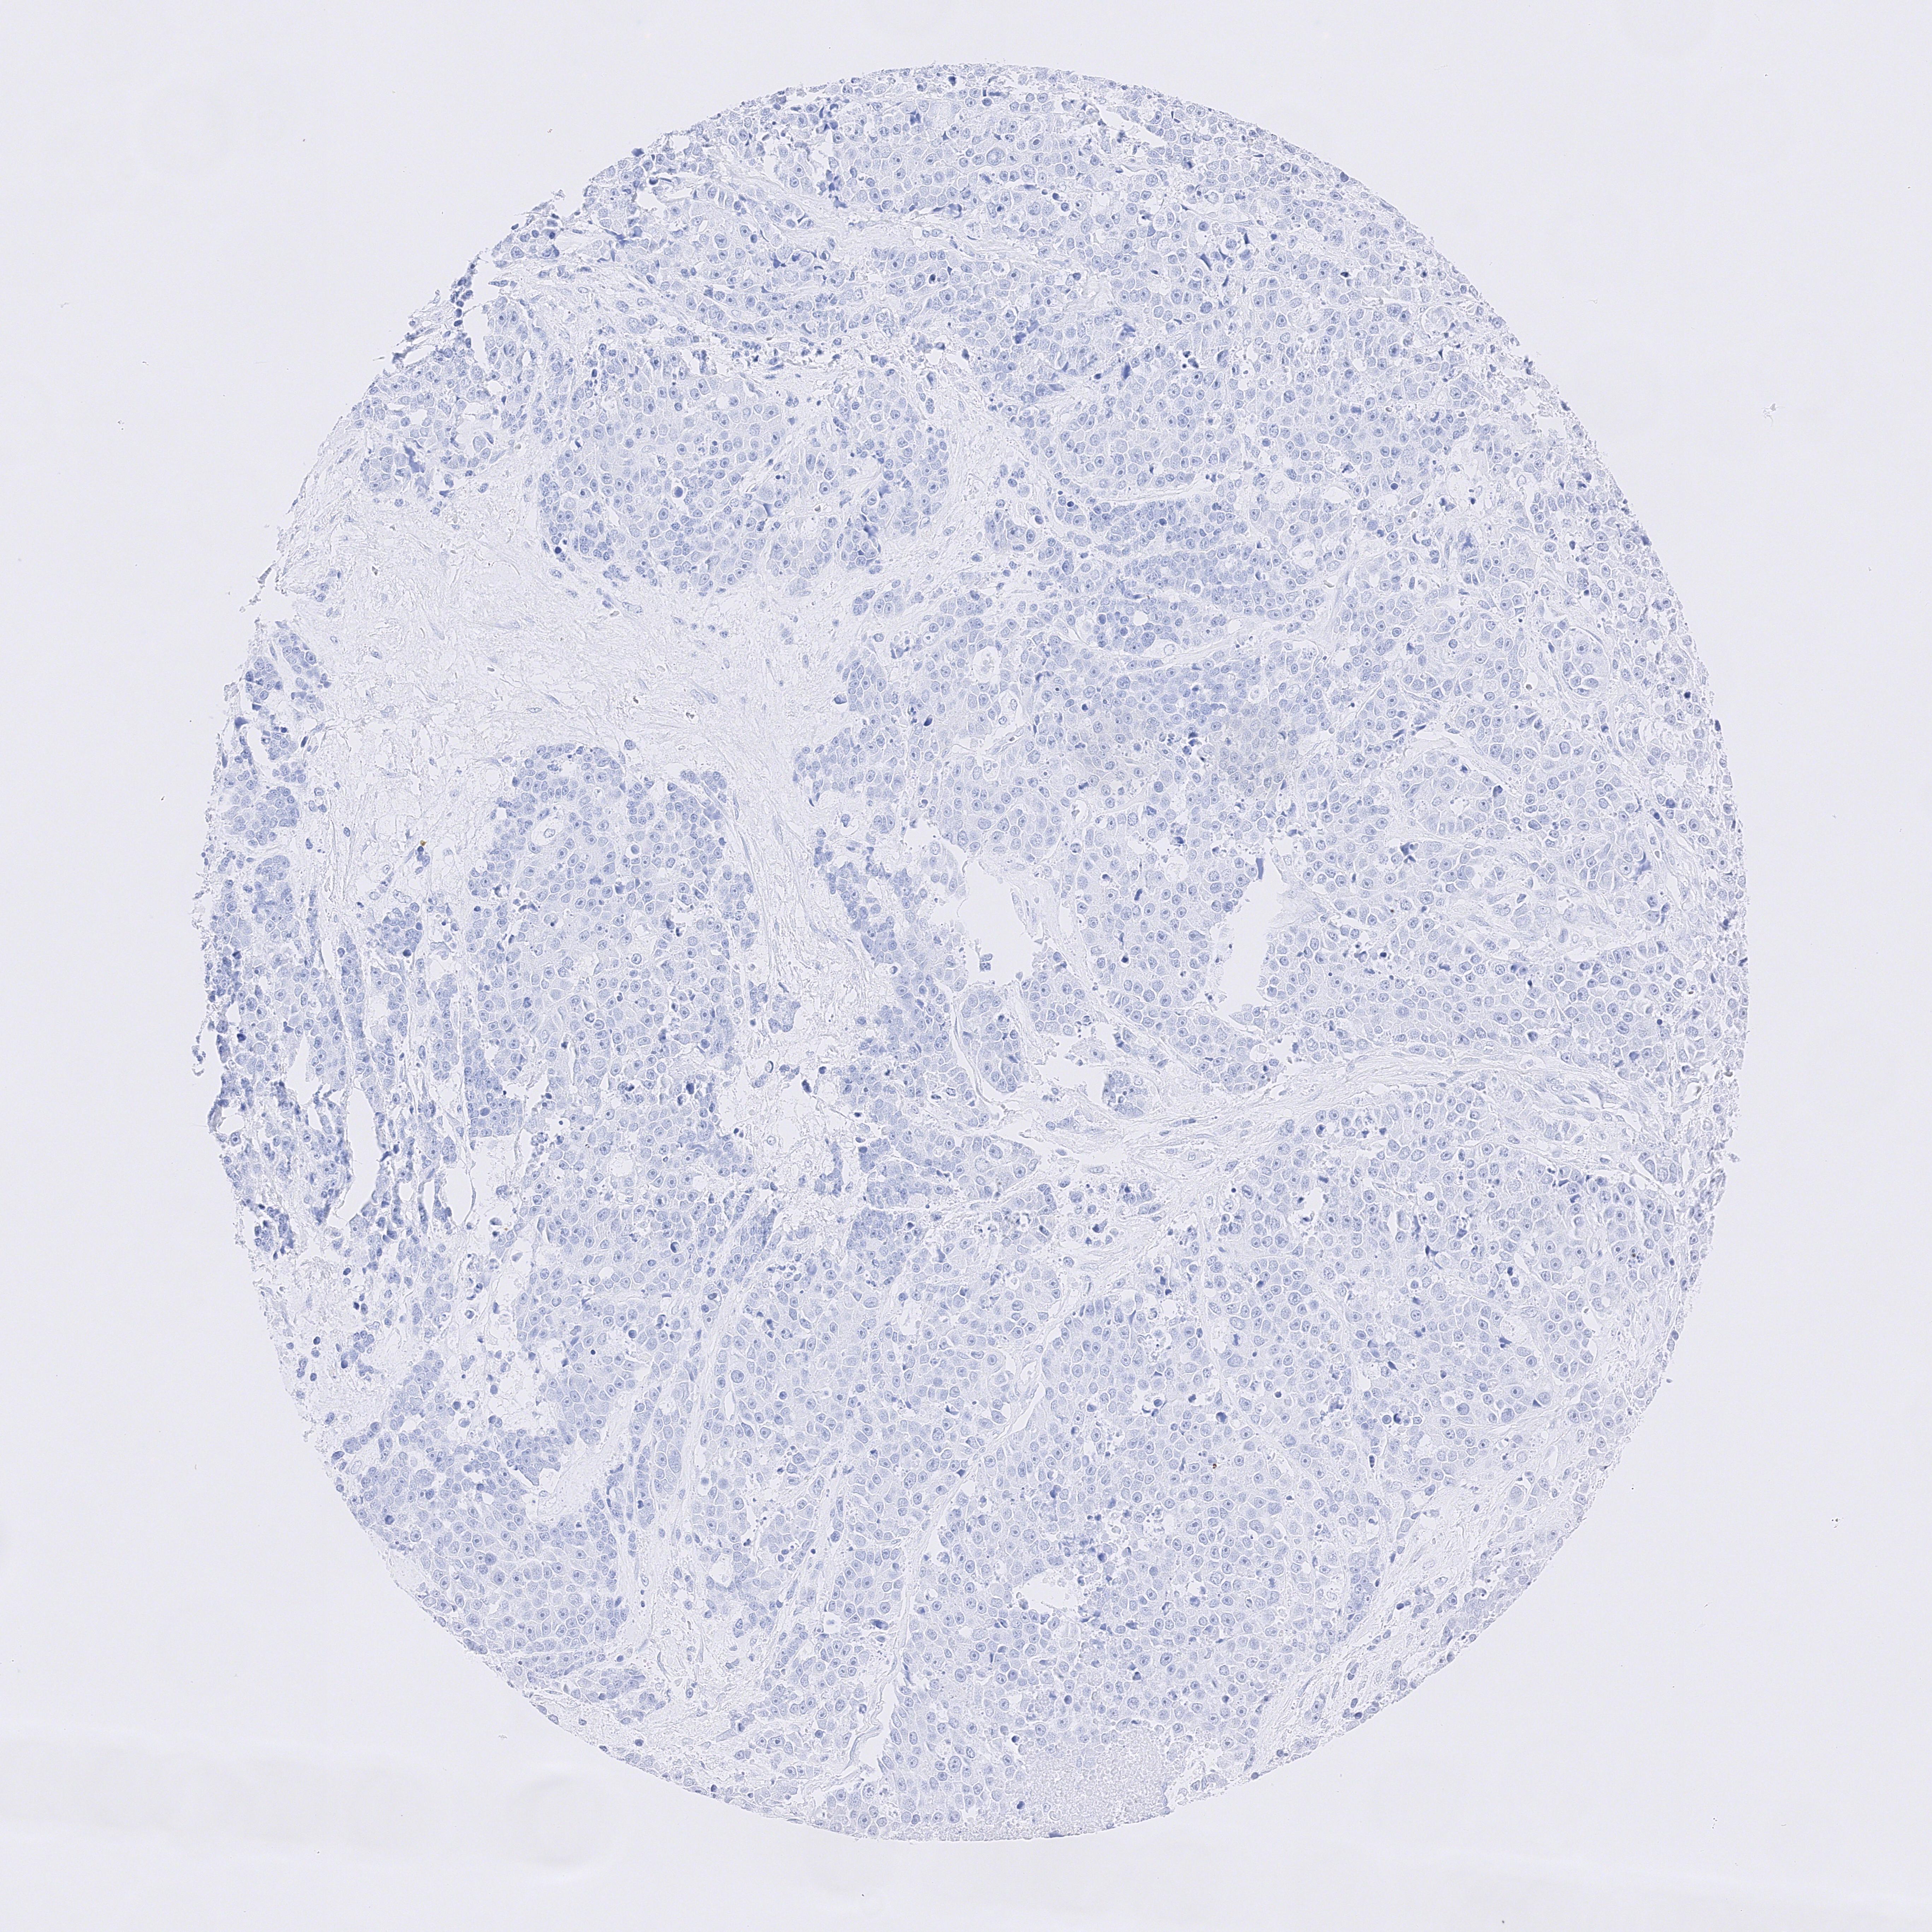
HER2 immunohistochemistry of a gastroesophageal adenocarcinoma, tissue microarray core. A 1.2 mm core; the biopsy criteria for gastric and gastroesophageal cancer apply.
HER2 score 0, negative.